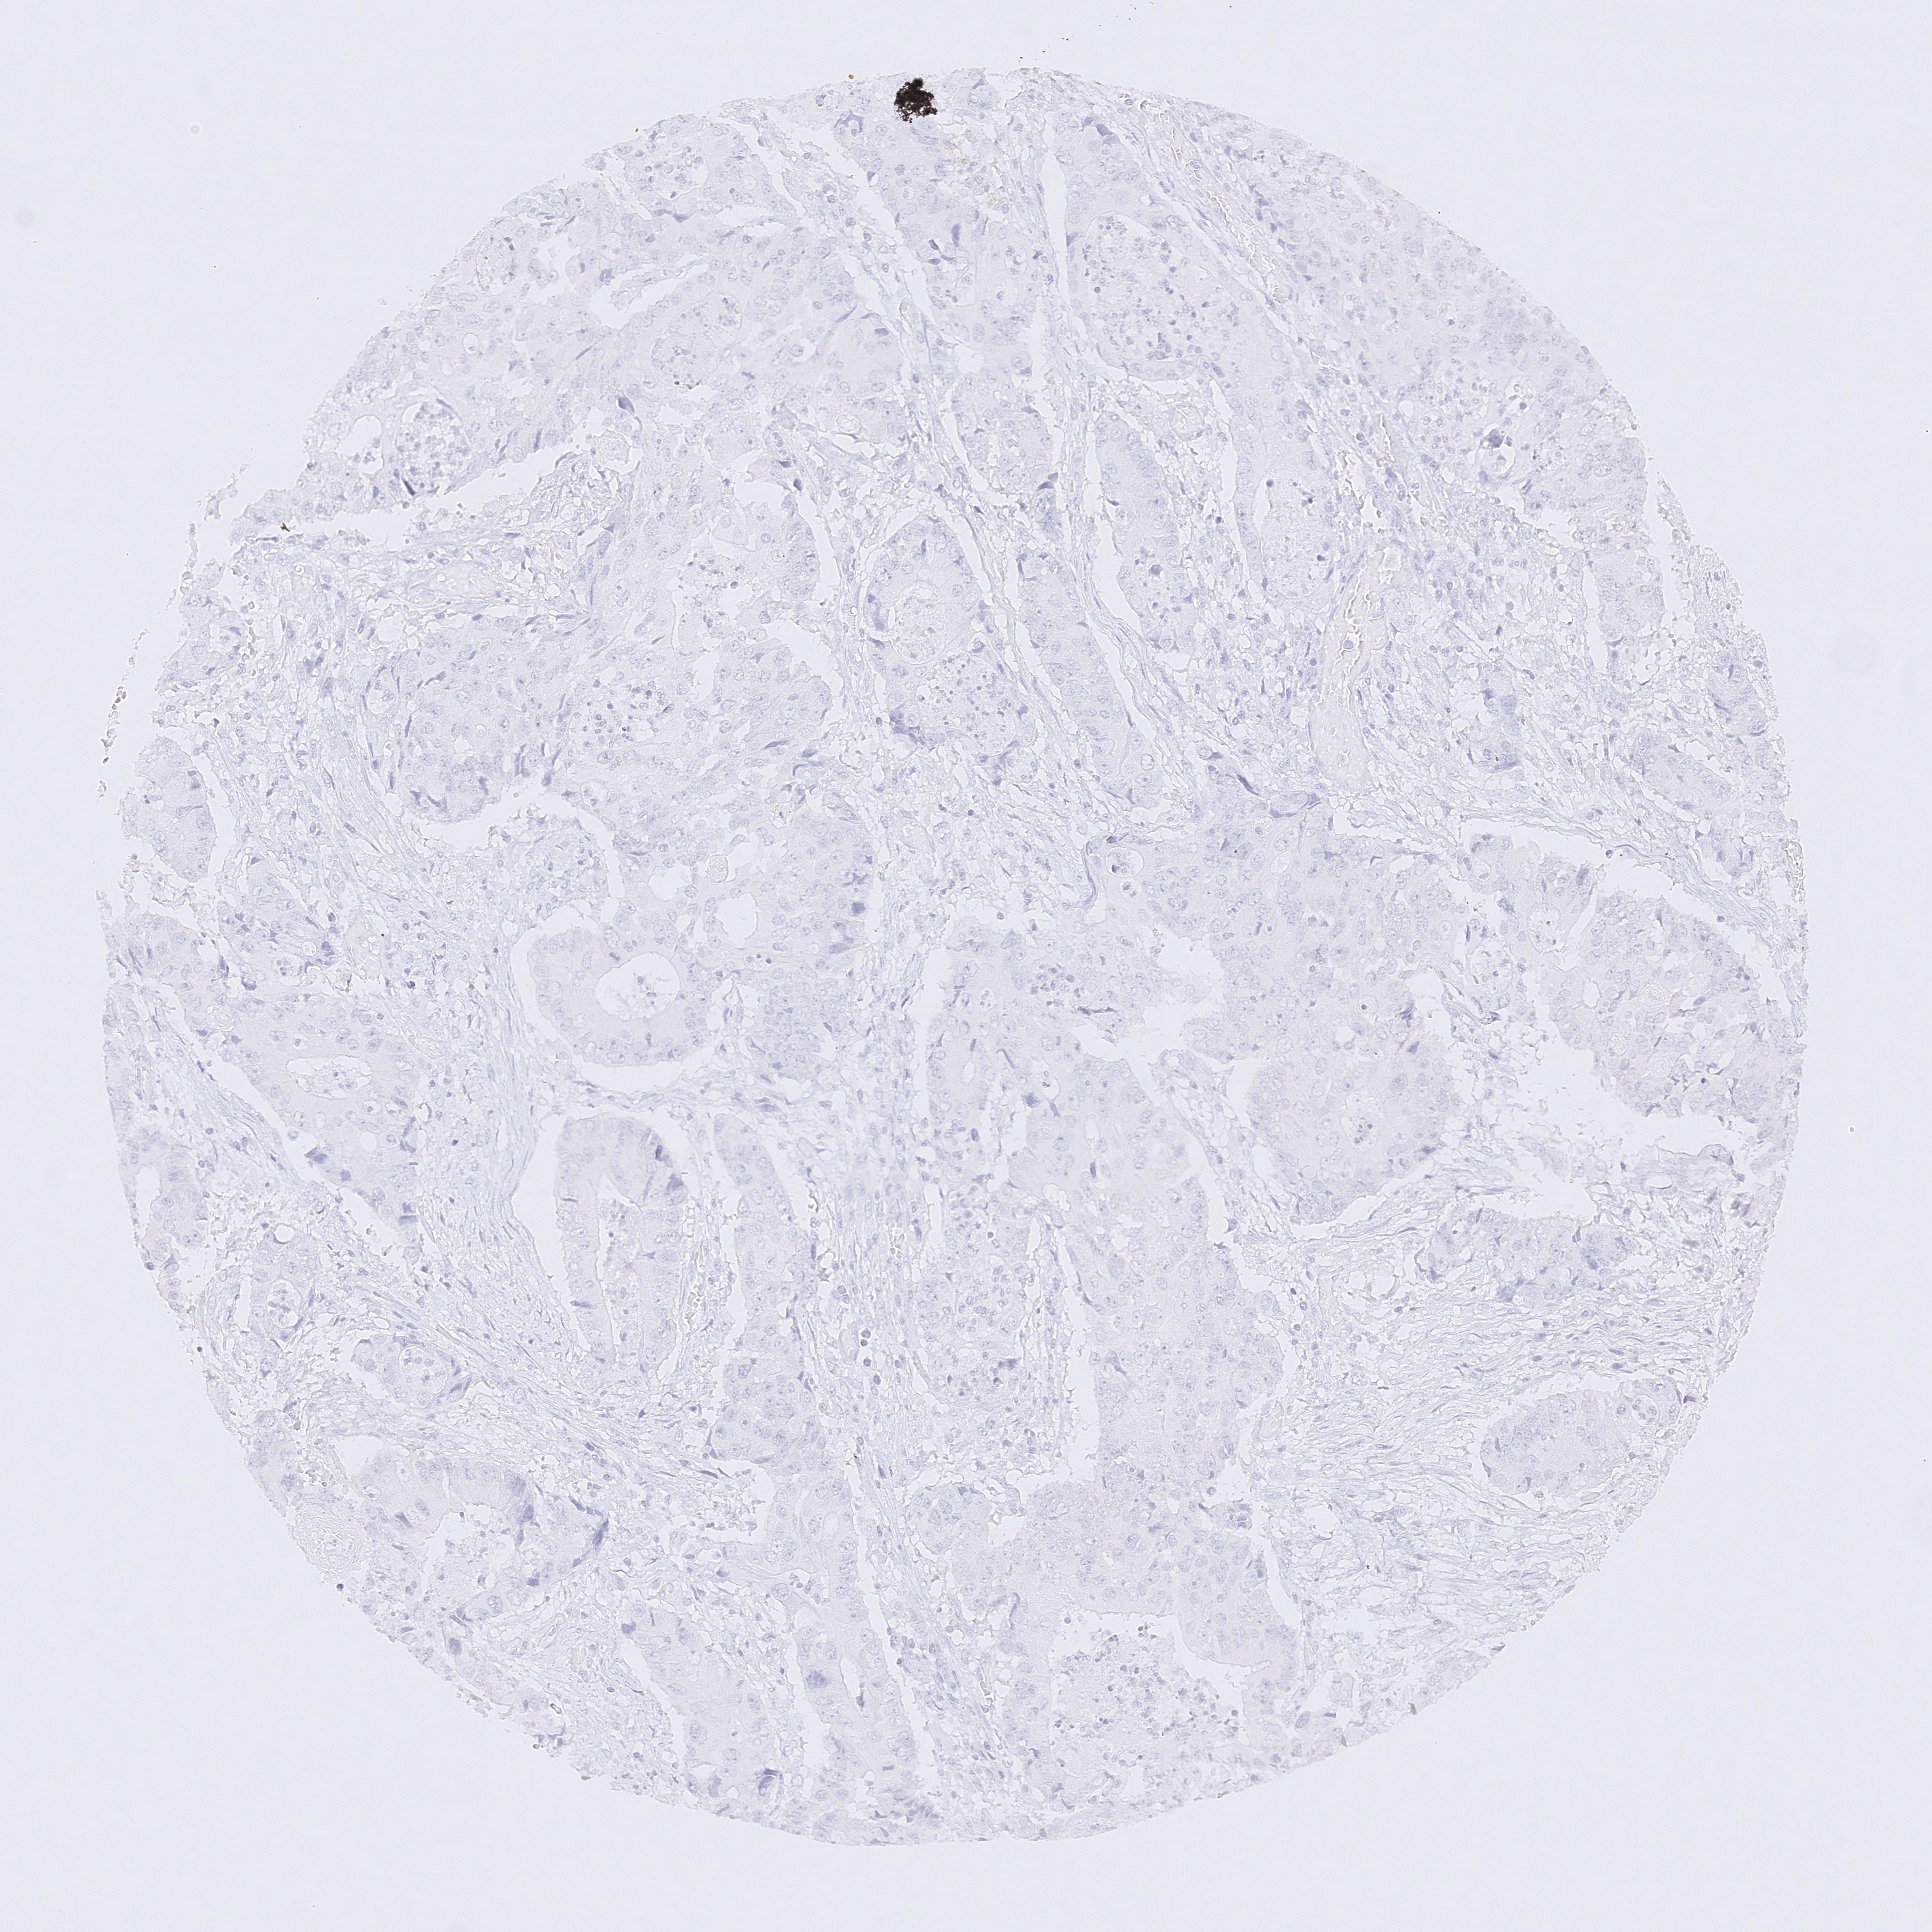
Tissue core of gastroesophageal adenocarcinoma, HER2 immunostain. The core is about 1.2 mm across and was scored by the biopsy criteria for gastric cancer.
HER2 score: 0 (negative).